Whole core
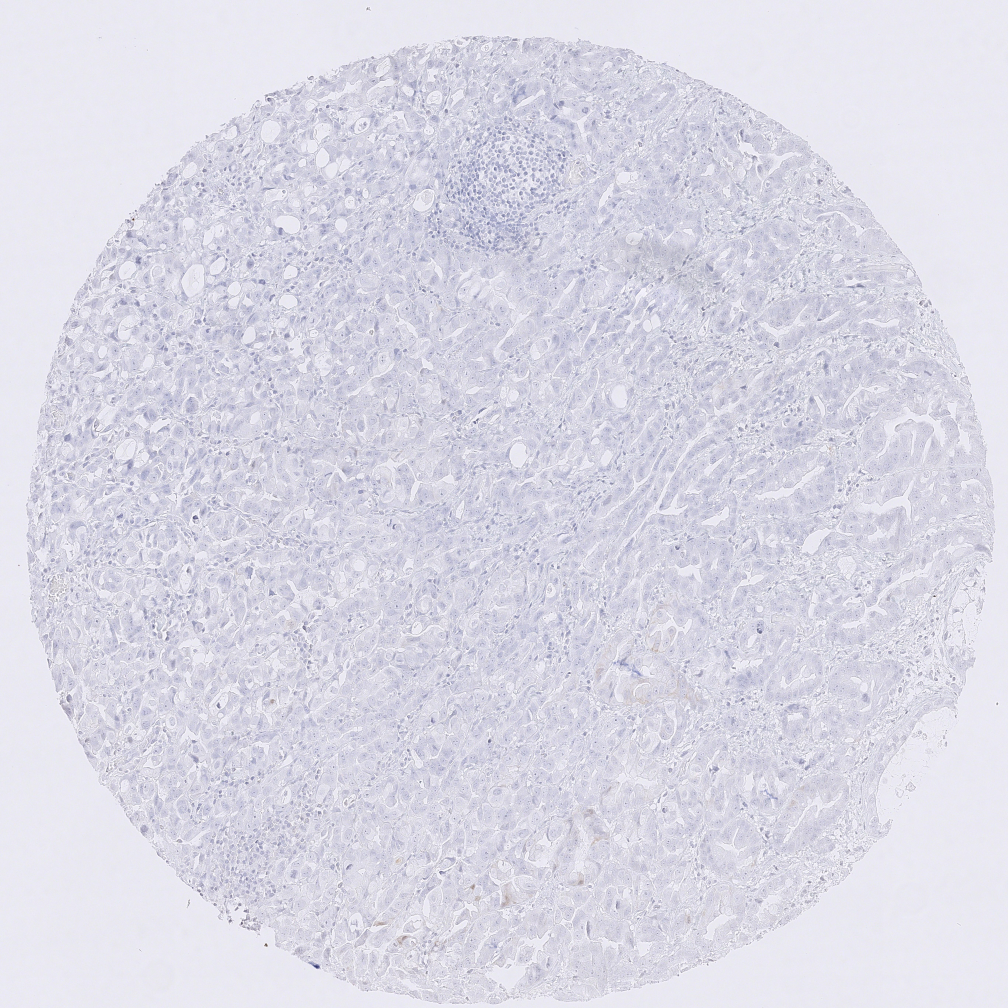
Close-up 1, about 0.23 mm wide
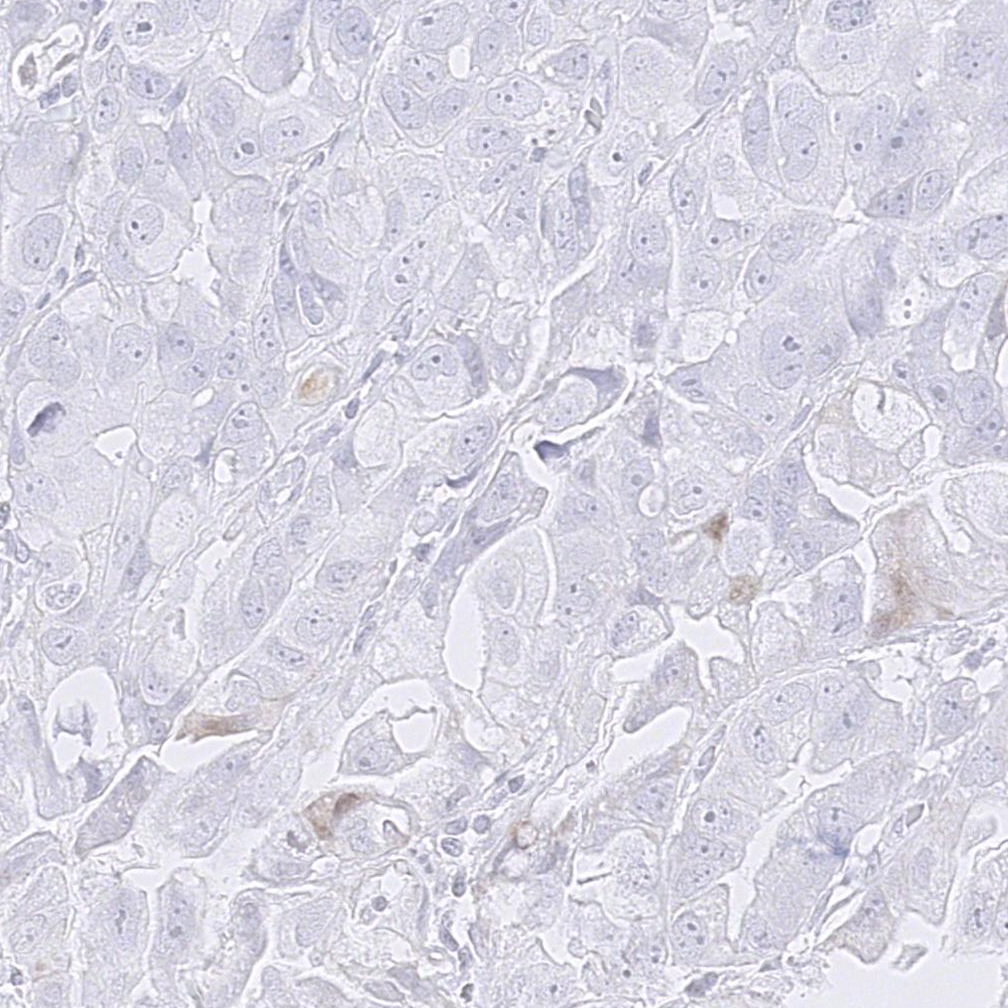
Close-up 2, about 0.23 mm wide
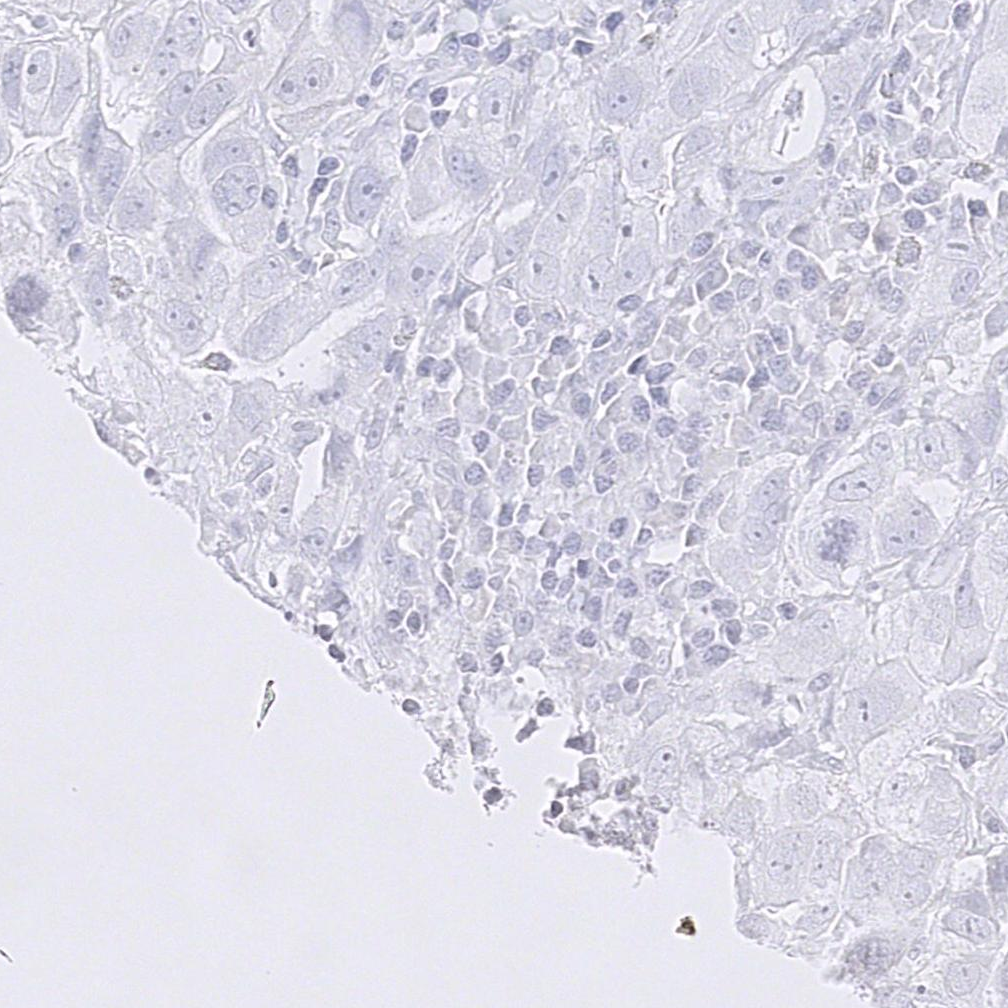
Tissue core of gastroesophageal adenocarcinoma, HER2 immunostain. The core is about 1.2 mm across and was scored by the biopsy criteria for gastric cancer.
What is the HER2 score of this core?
HER2 score: 0, negative. This score means no group of 5 or more tumor cells with membrane staining.